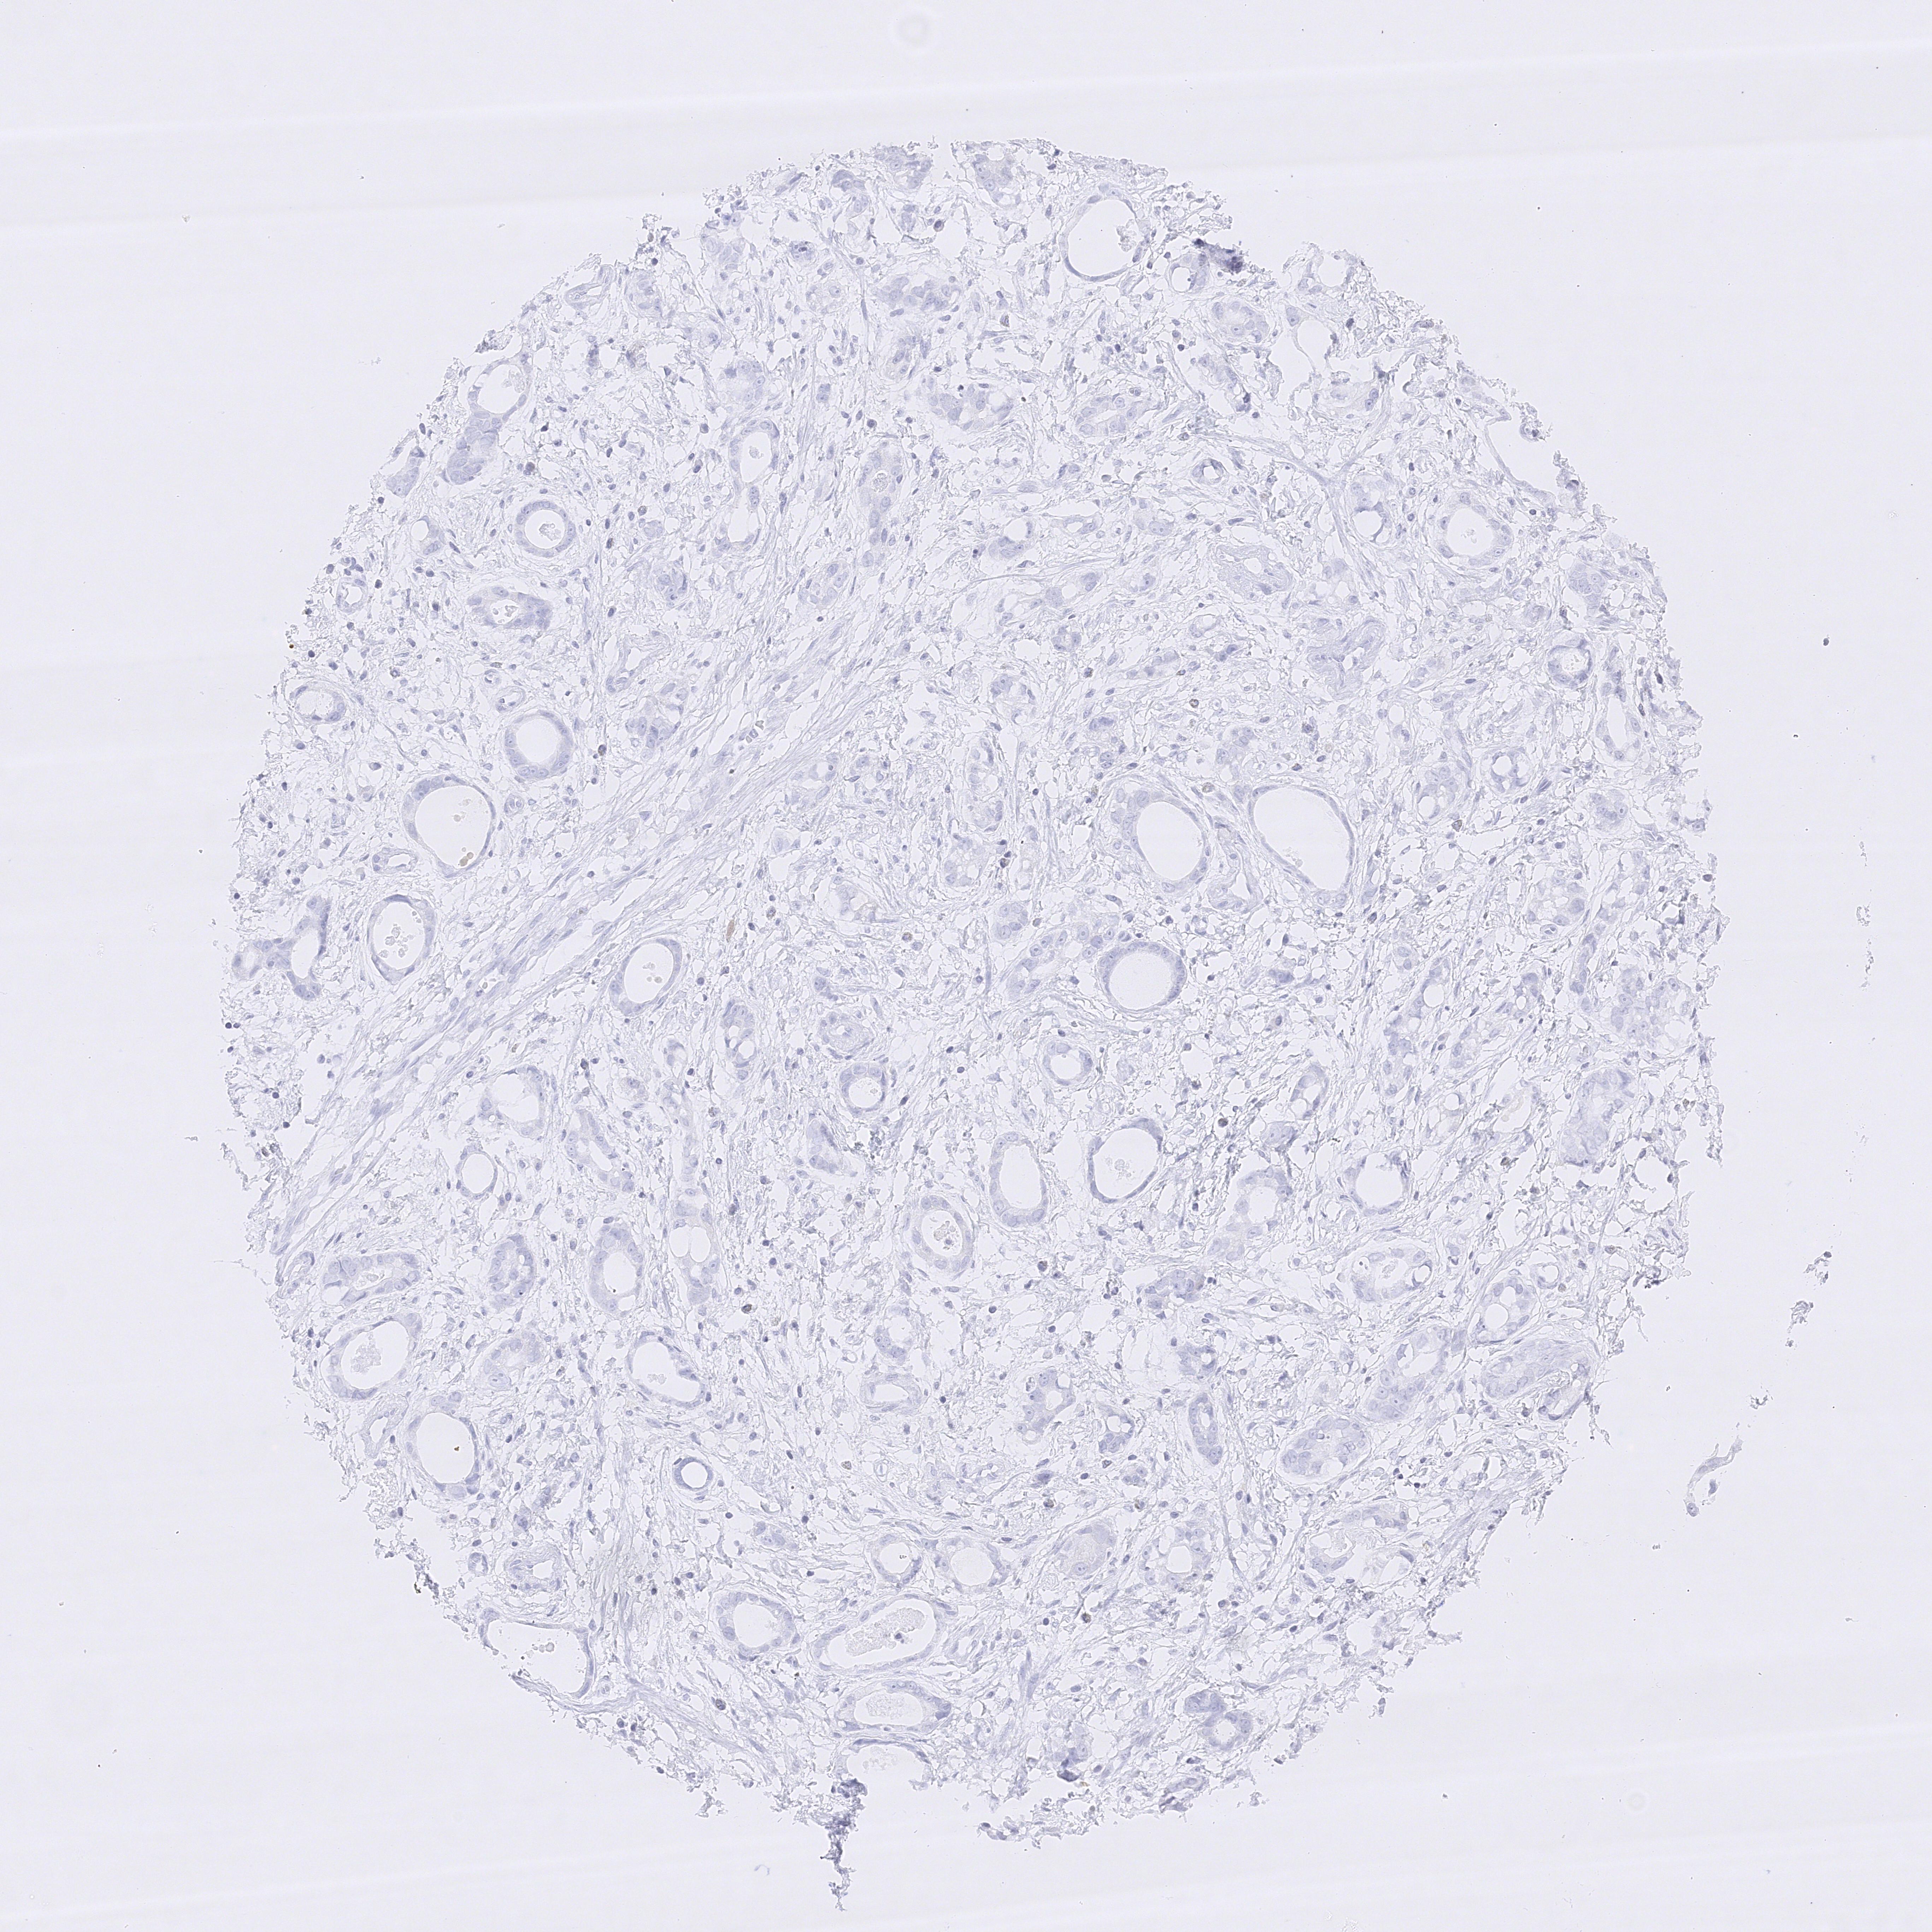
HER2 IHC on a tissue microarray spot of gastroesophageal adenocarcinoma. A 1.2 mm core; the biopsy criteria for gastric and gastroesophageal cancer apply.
HER2 IHC score 0, defined as no group of 5 or more tumor cells with membrane staining. The result is negative.